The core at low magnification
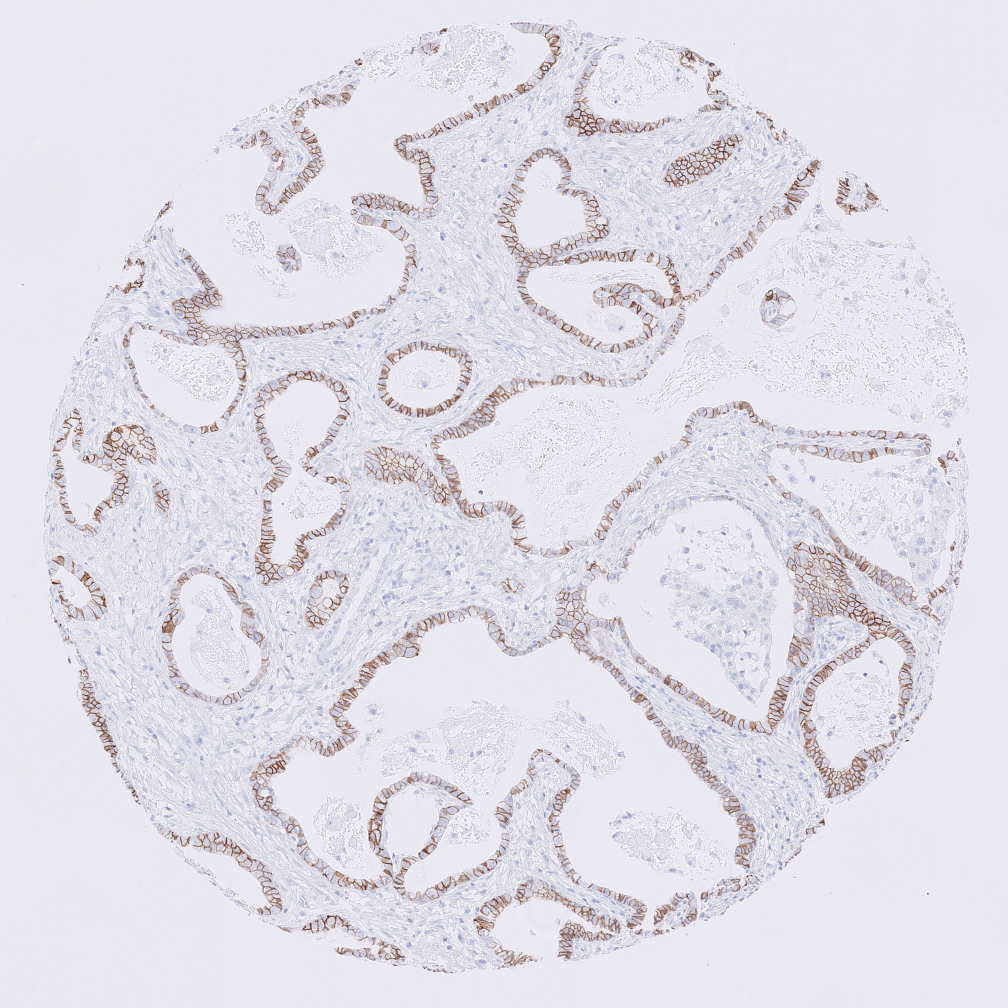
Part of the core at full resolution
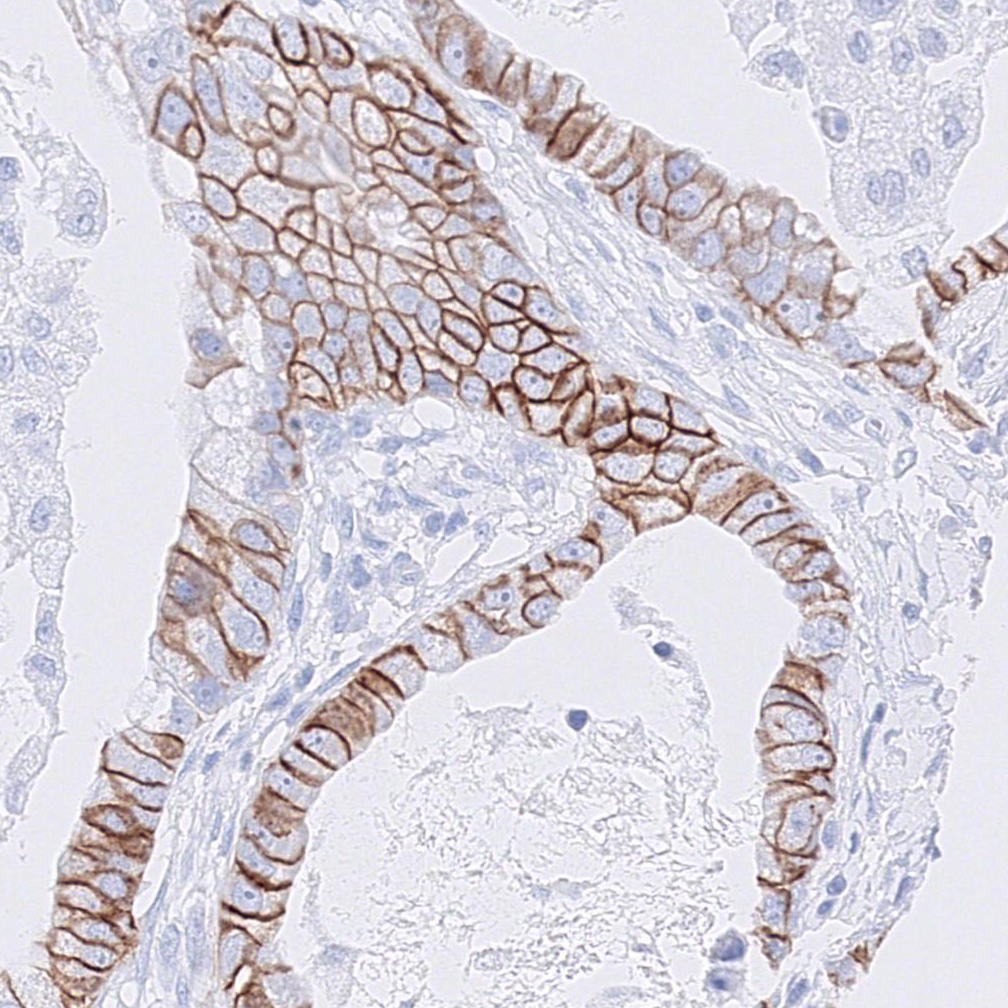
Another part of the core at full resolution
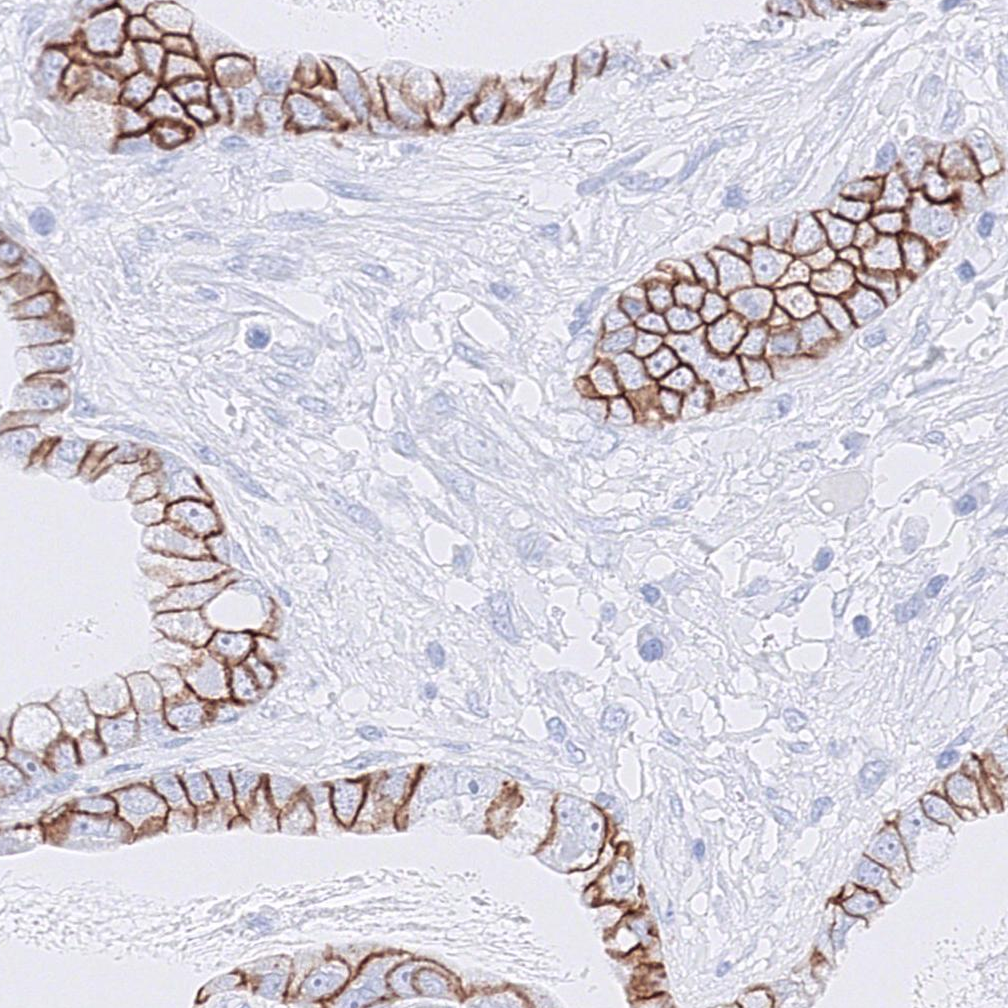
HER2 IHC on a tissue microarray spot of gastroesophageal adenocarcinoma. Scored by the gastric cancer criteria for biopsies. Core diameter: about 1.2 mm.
HER2 IHC score: 3+ (positive).